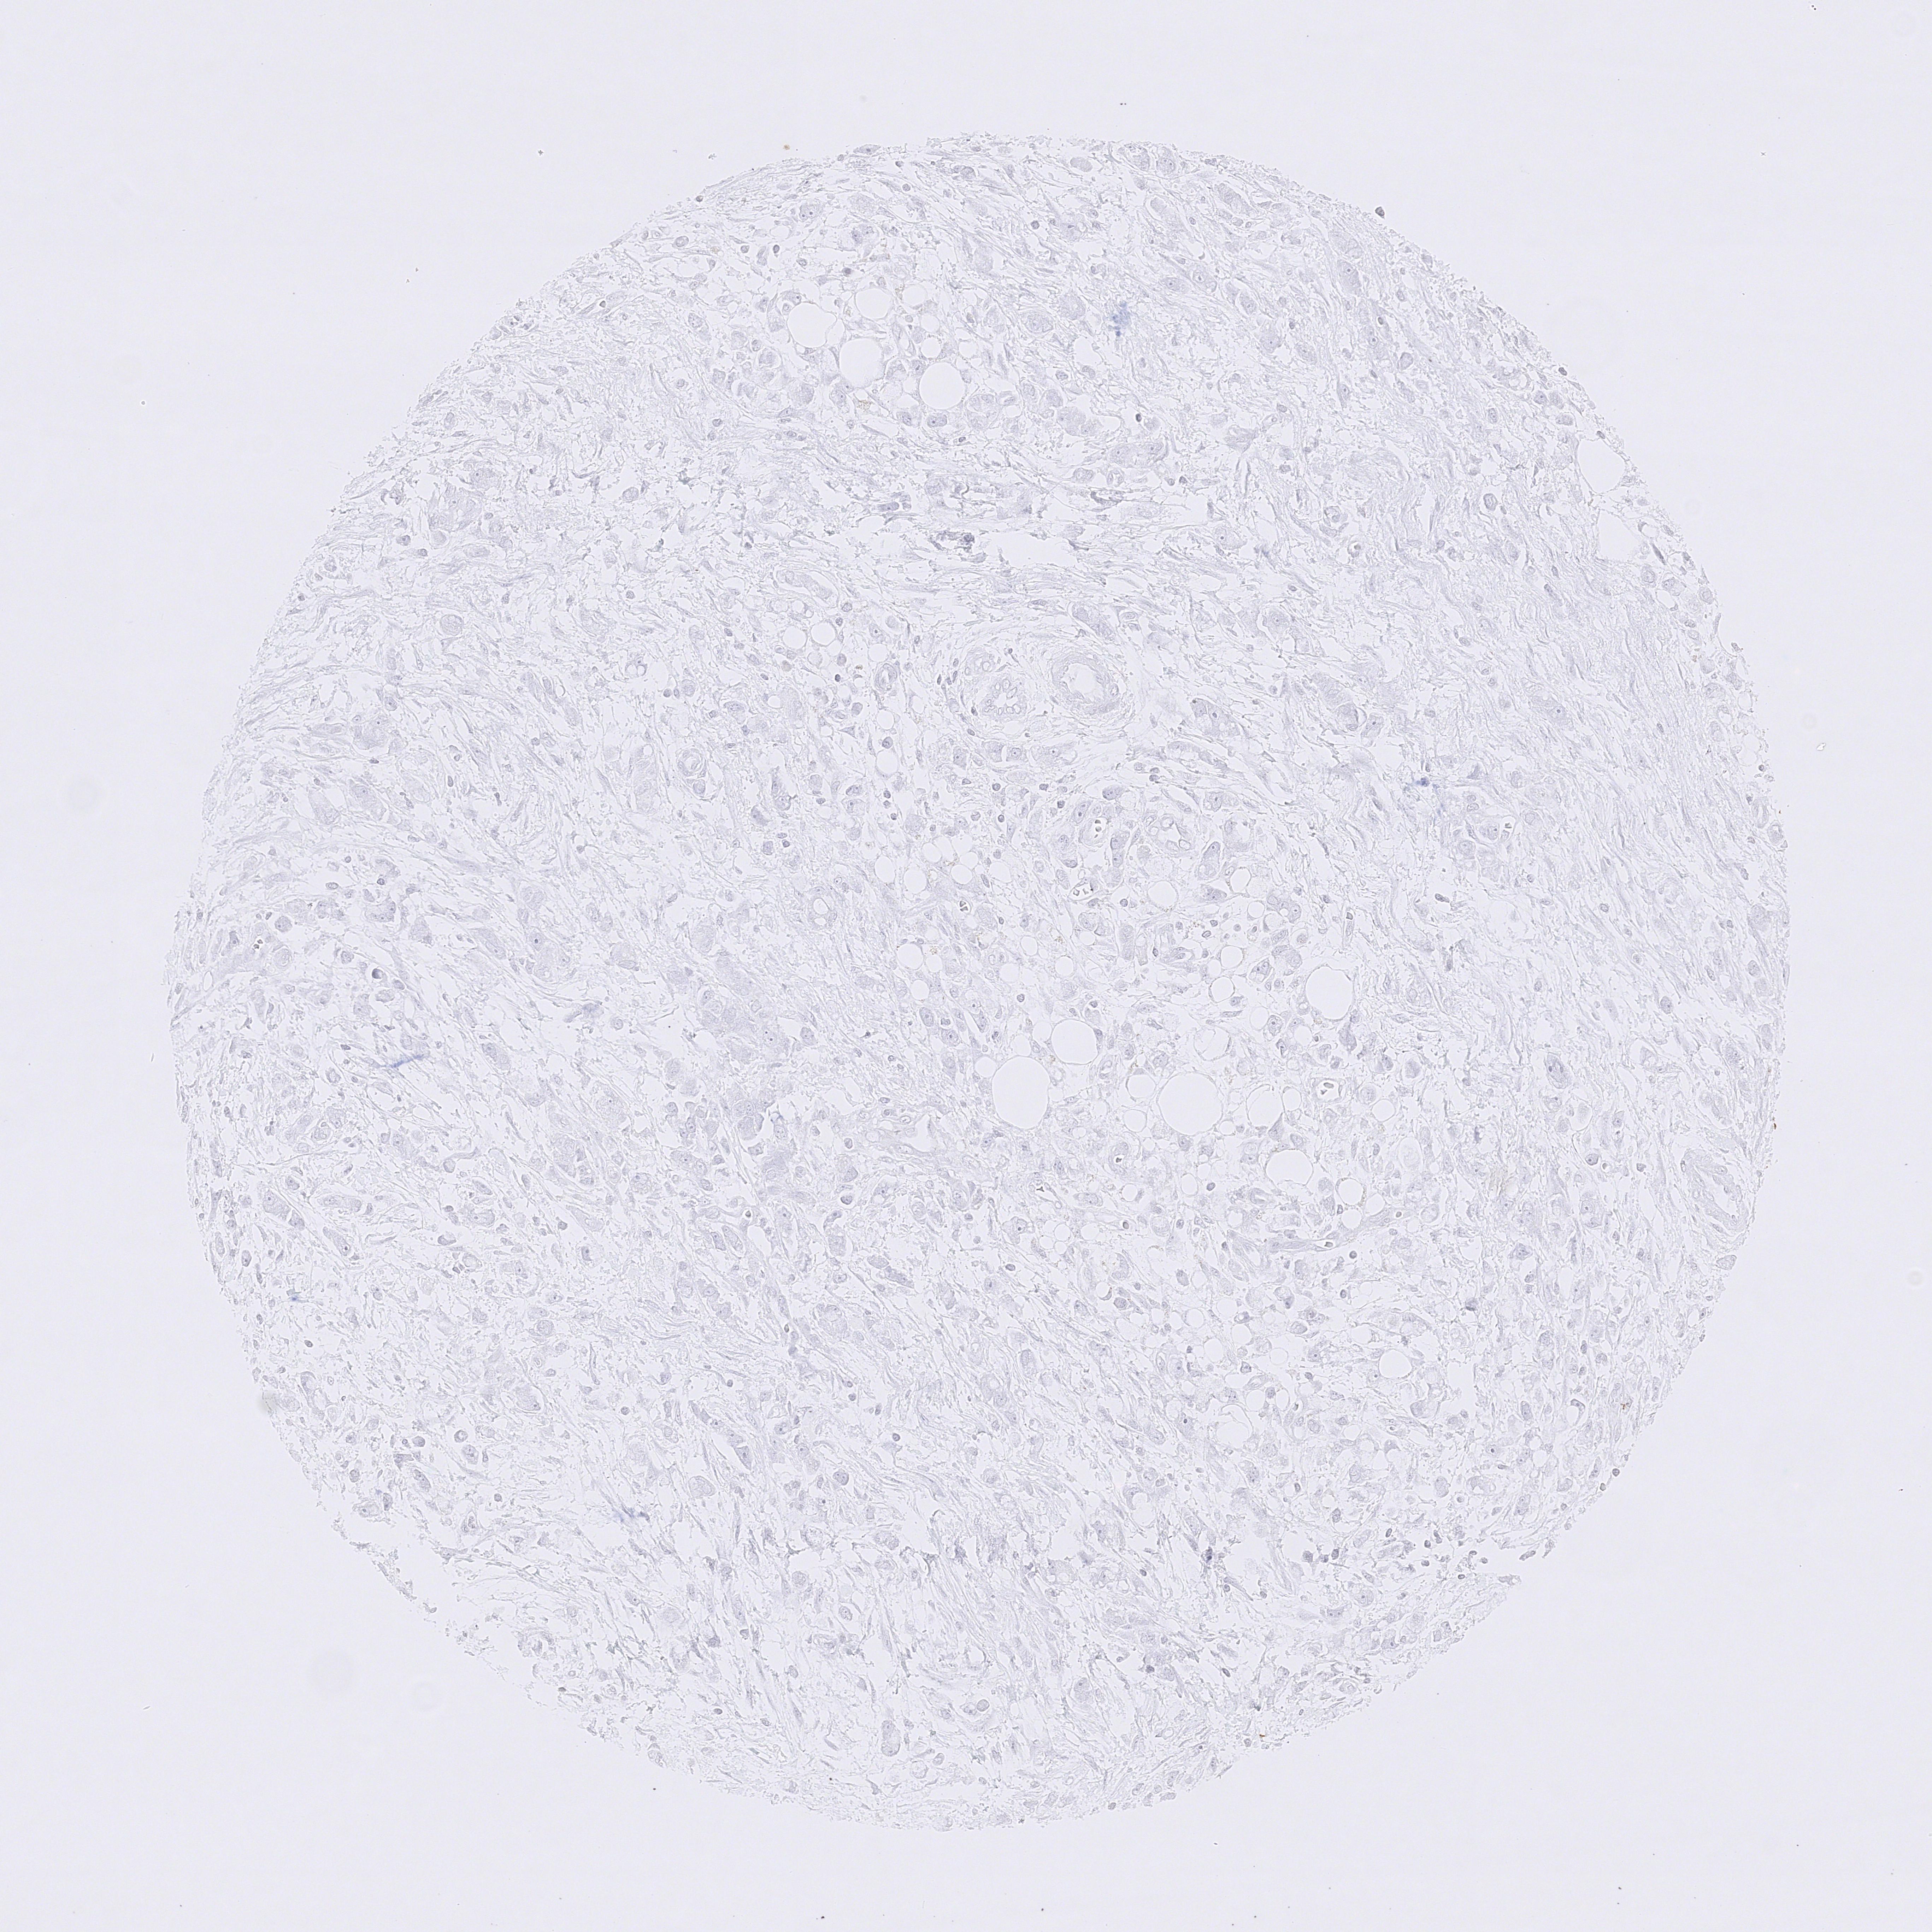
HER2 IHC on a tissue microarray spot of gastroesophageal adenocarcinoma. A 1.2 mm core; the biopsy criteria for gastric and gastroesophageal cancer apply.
IHC score: 0
Interpretation: negative